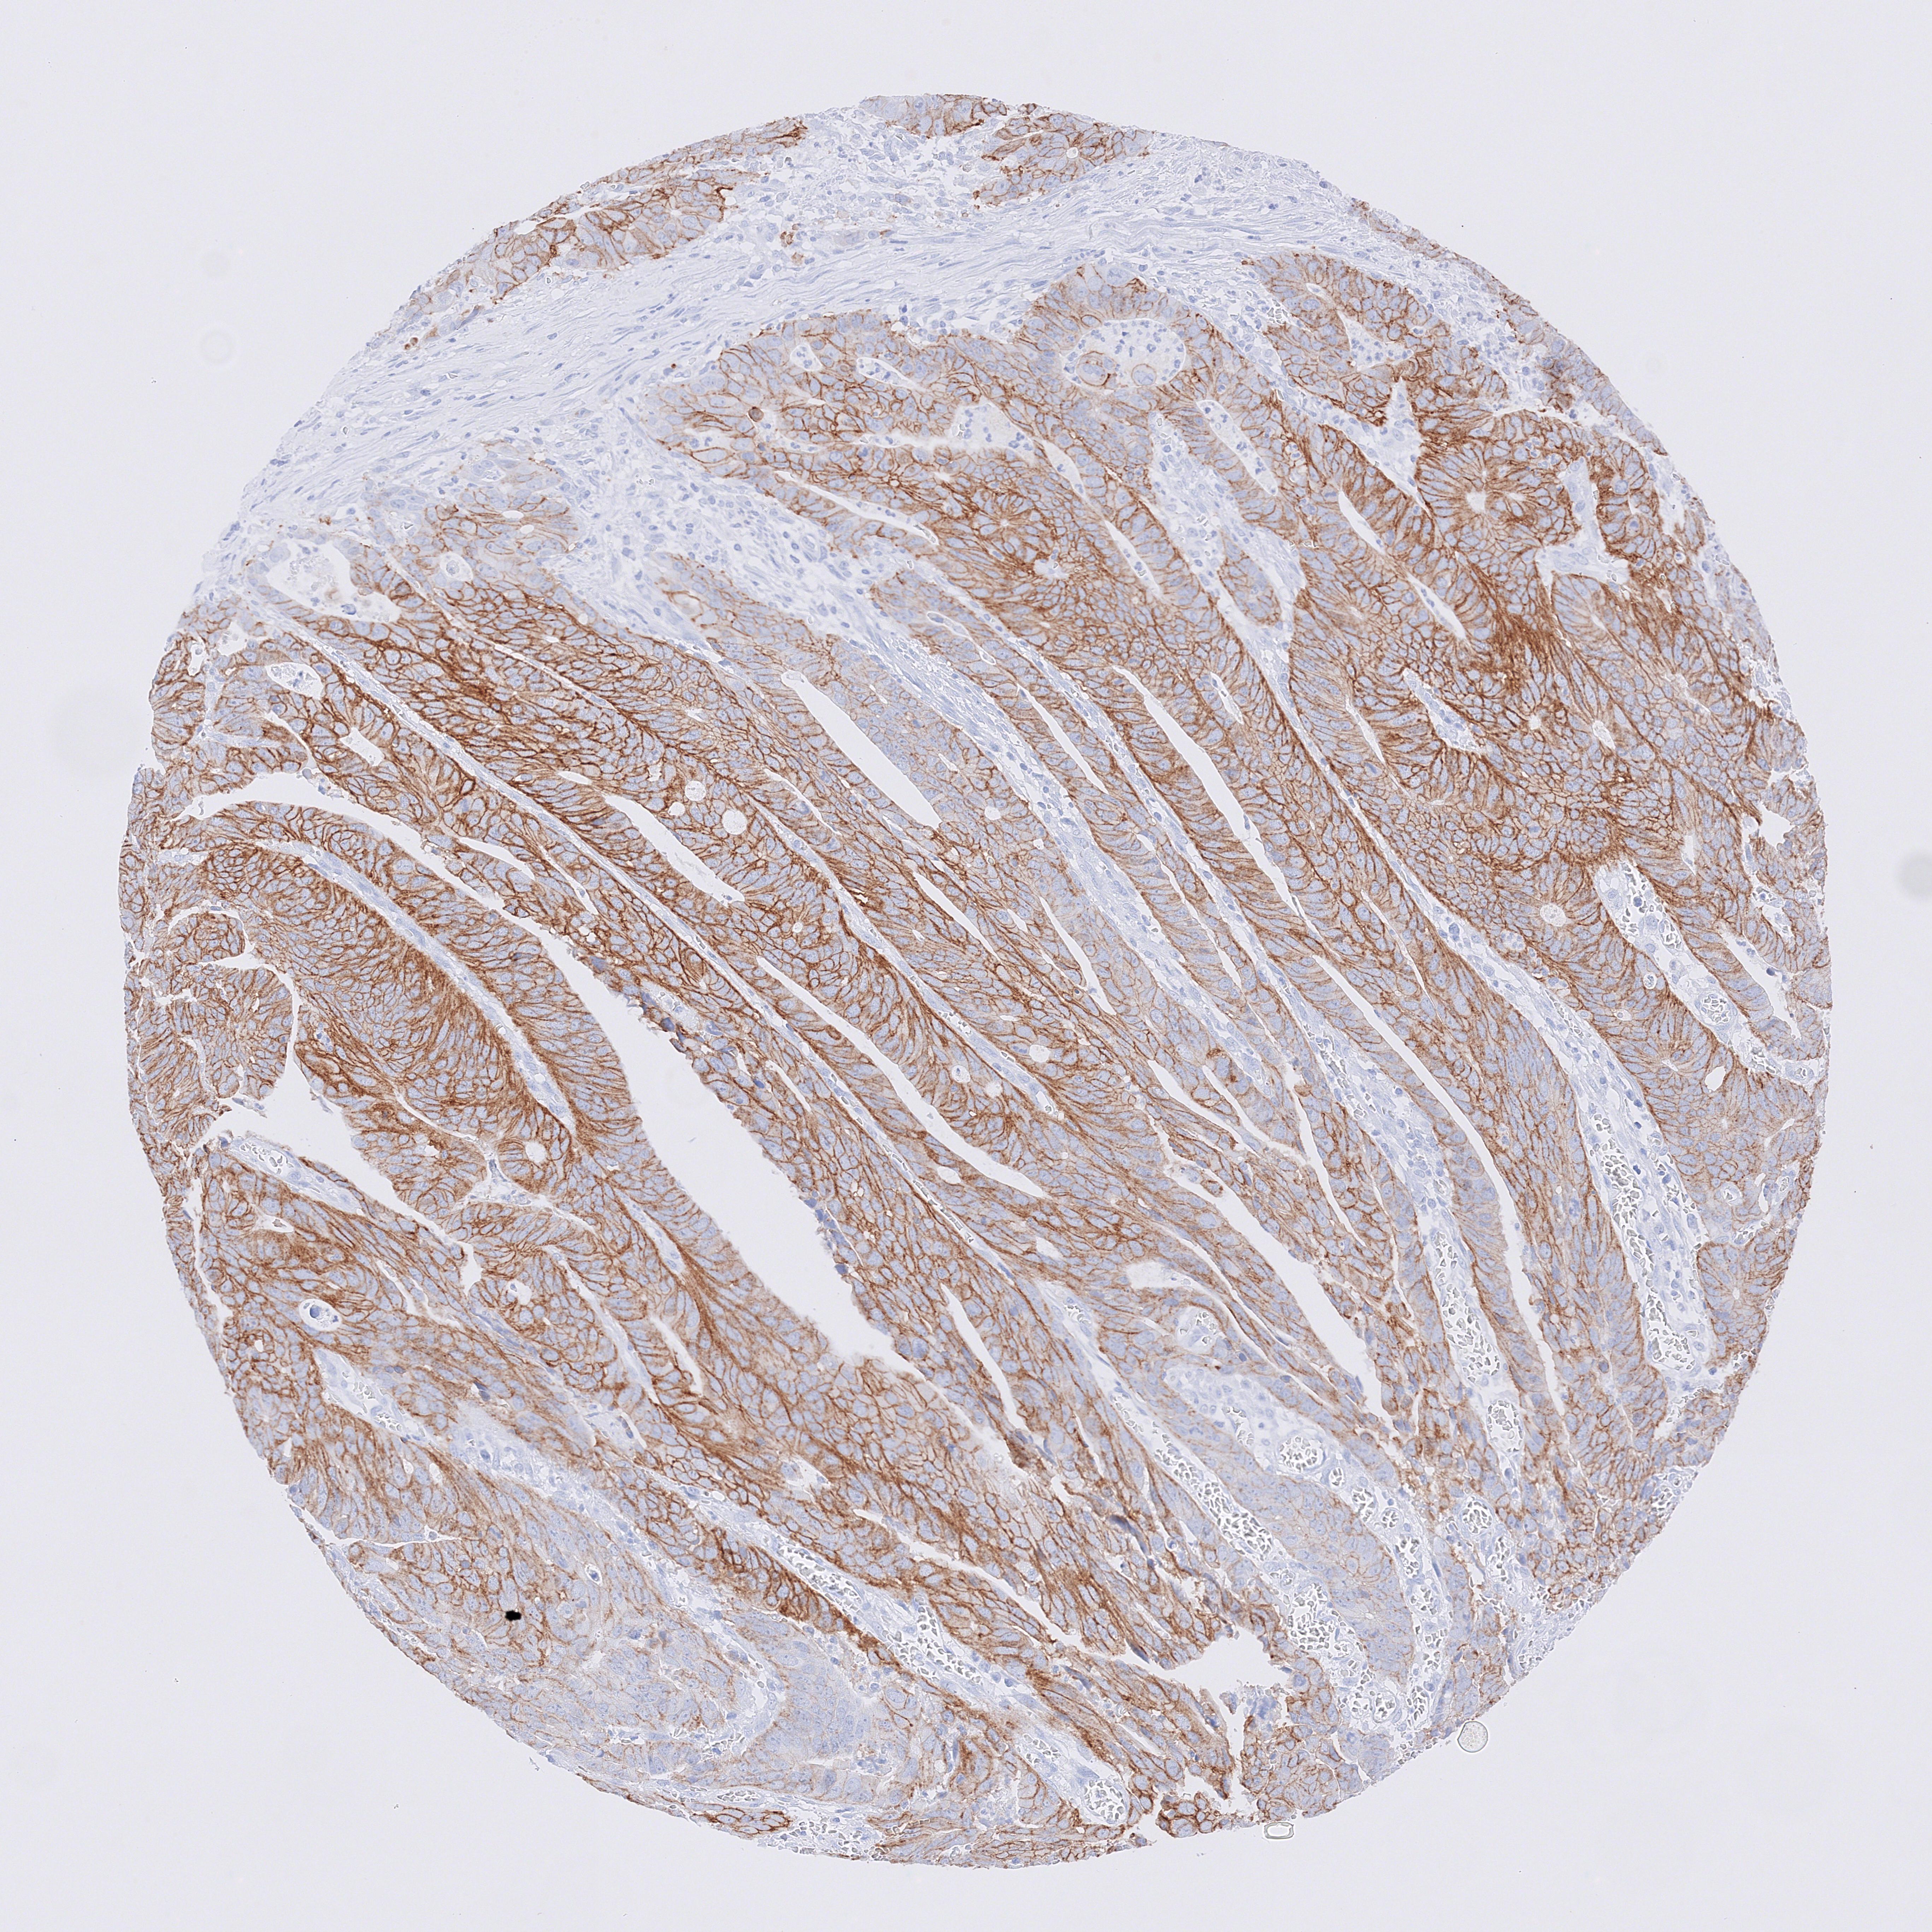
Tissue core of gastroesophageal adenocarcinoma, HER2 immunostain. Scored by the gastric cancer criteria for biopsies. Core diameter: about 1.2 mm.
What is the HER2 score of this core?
Positive for HER2 by immunohistochemistry (score 3+).